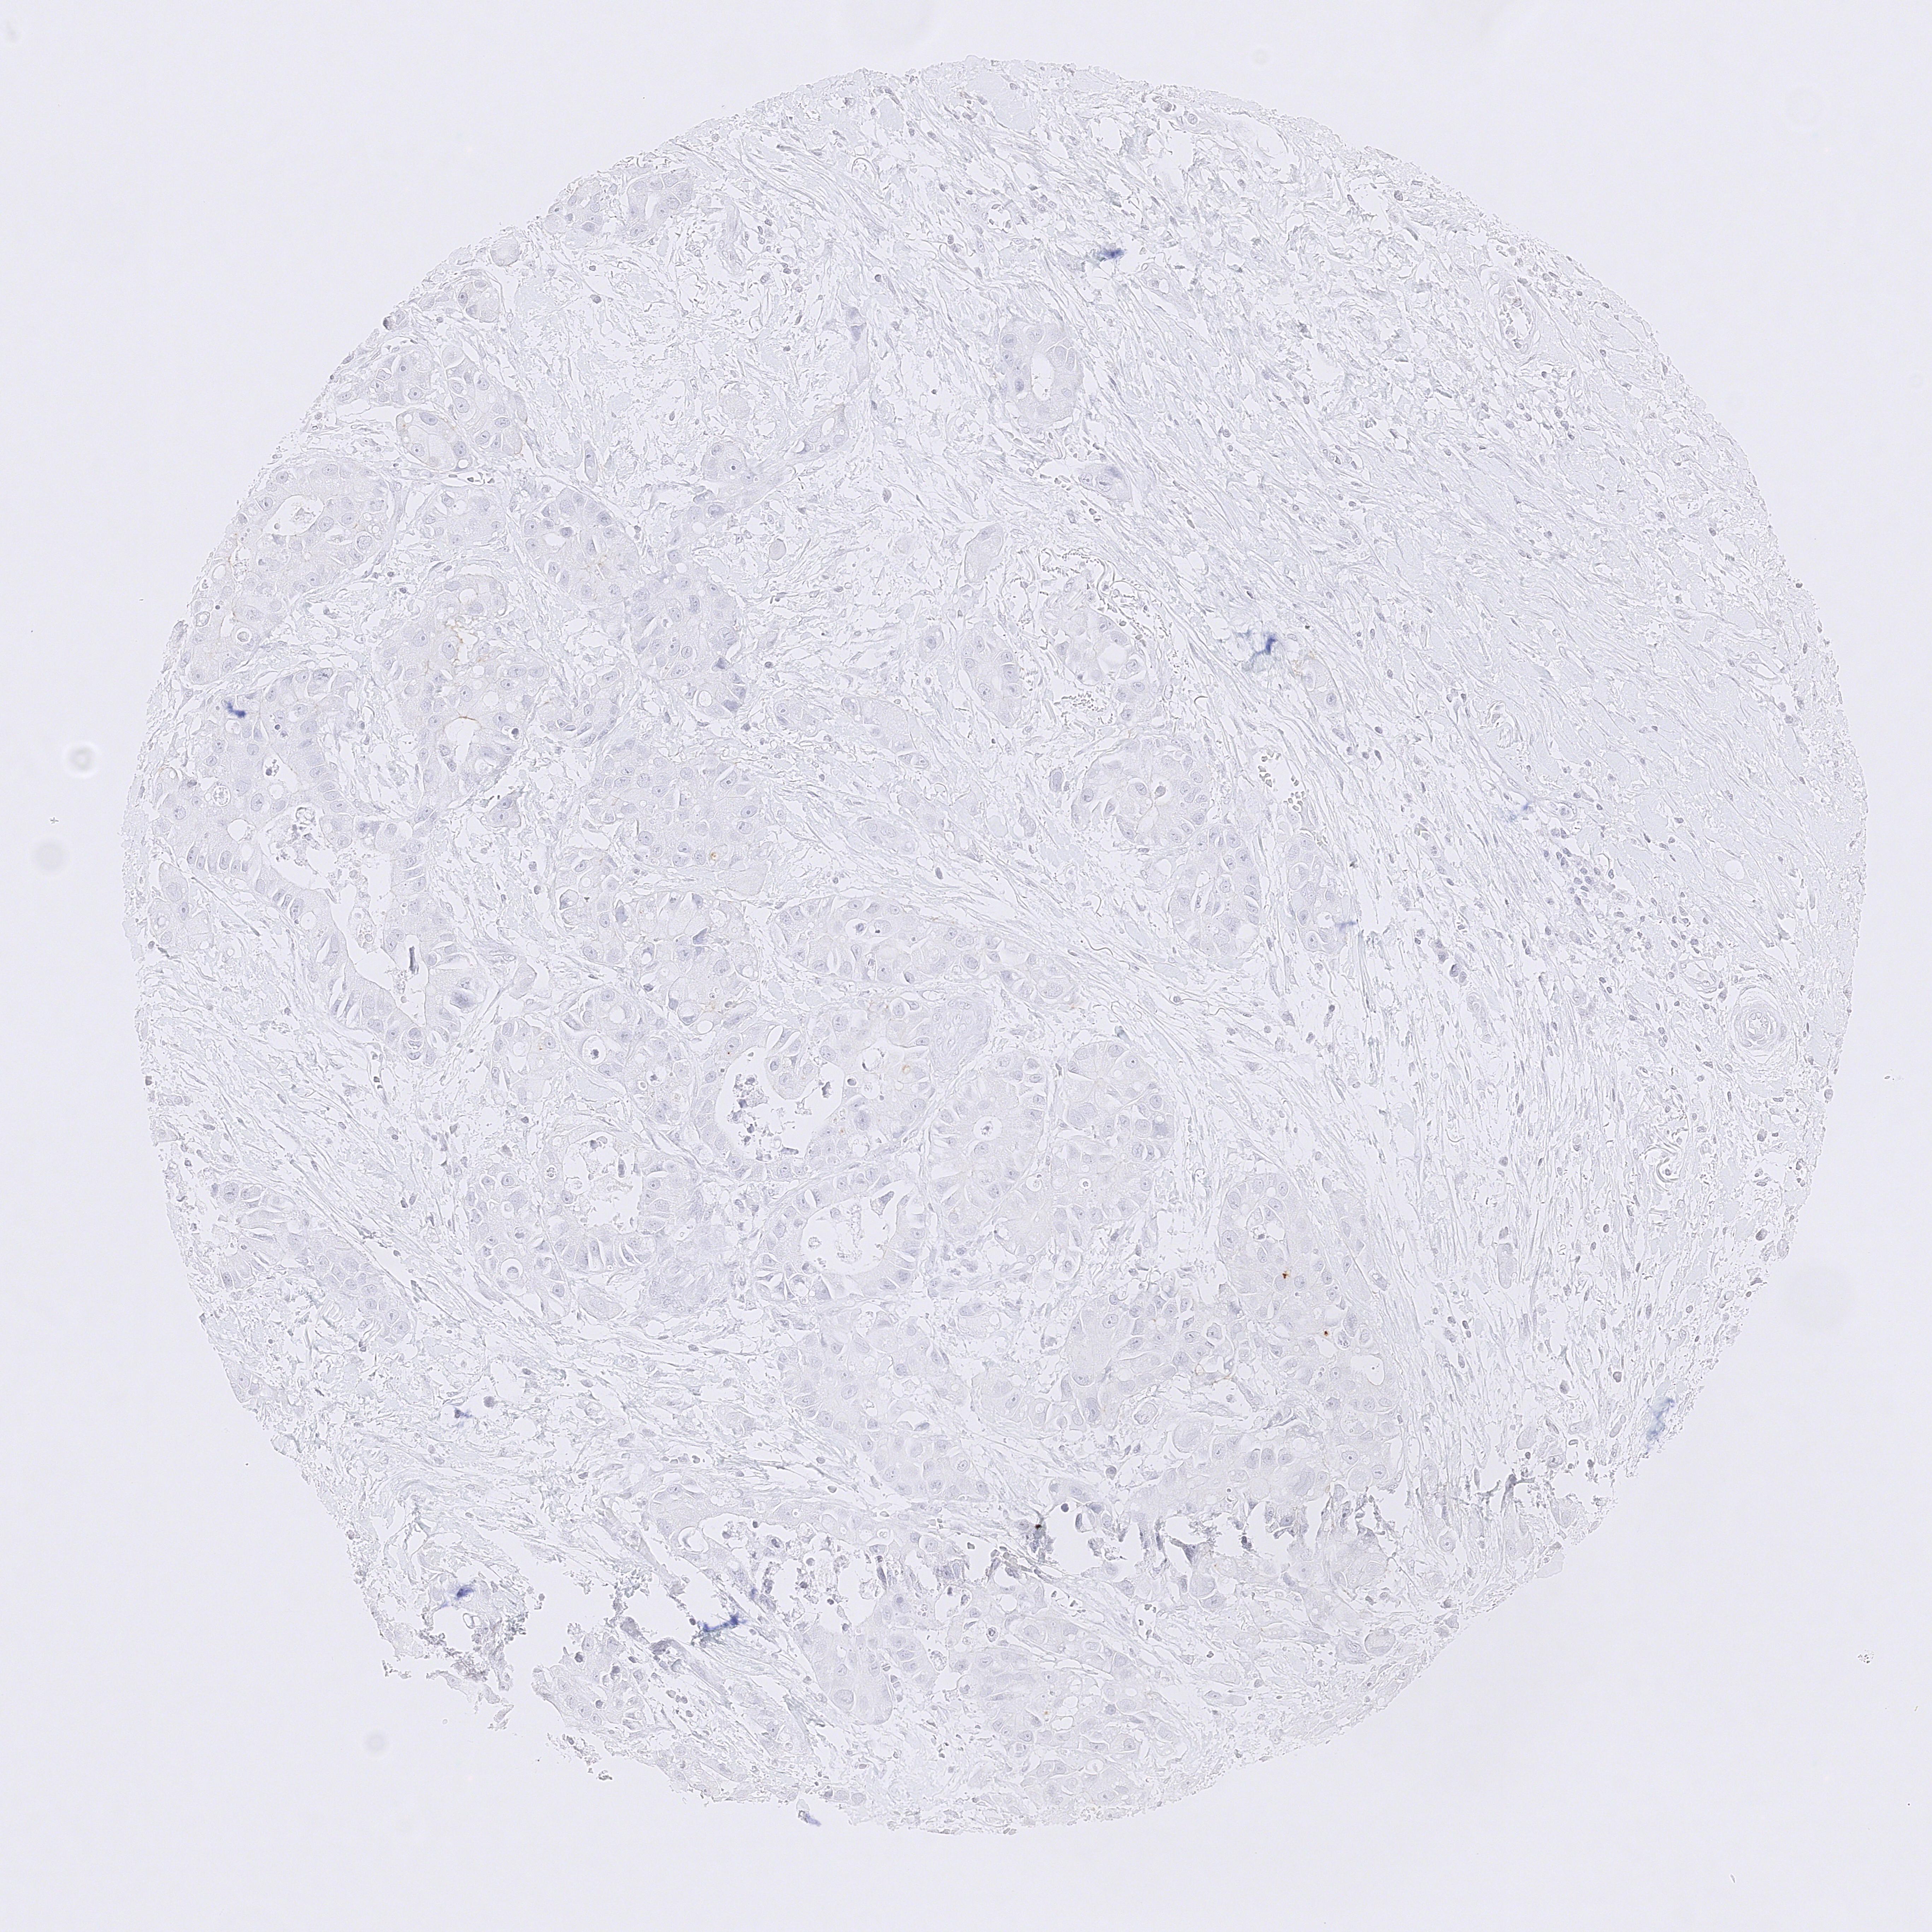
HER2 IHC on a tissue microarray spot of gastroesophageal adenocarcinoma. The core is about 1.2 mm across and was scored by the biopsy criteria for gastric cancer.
HER2 IHC score: 0
Interpretation: negative